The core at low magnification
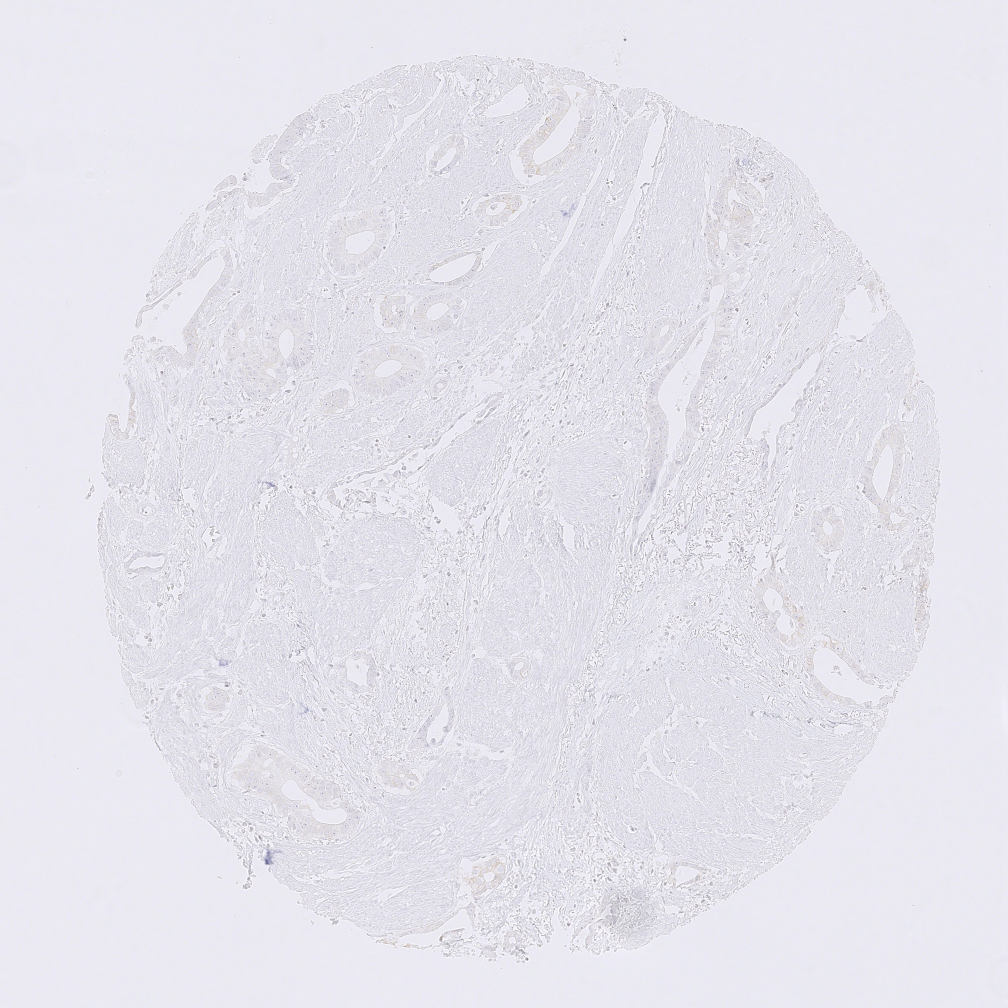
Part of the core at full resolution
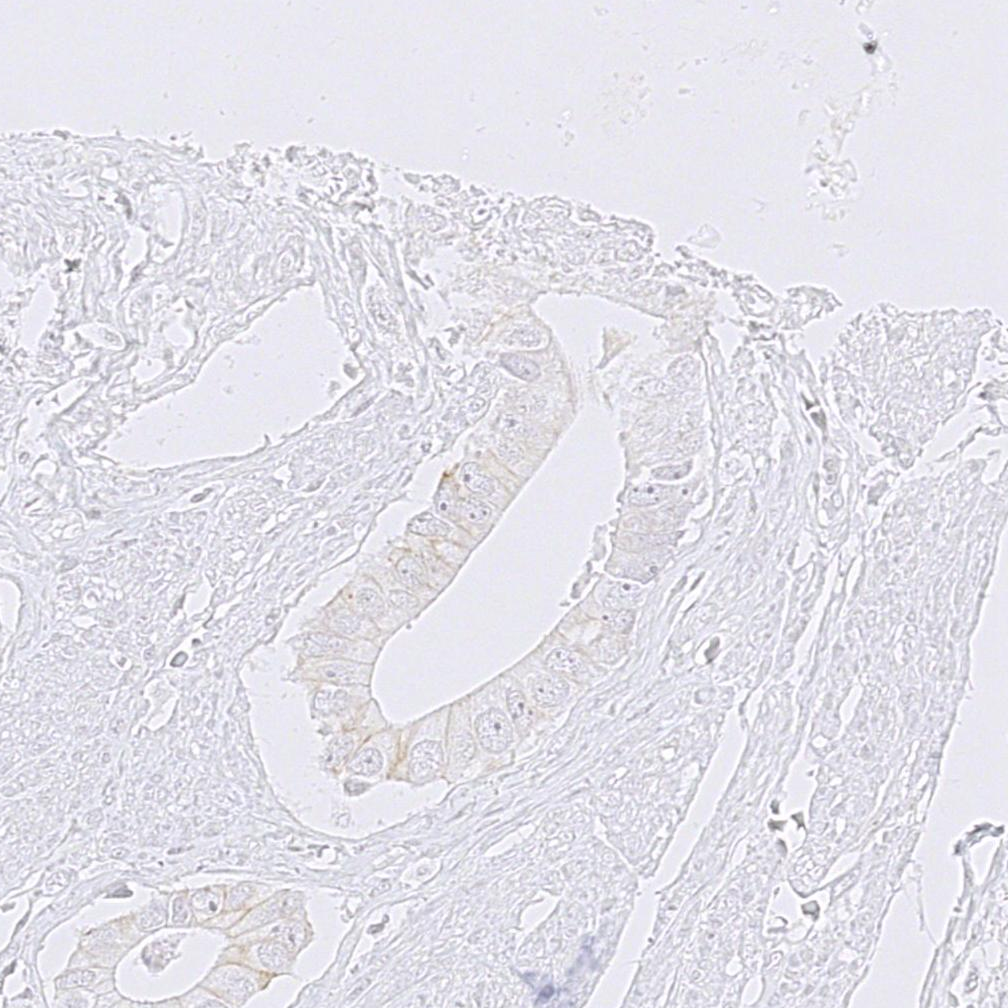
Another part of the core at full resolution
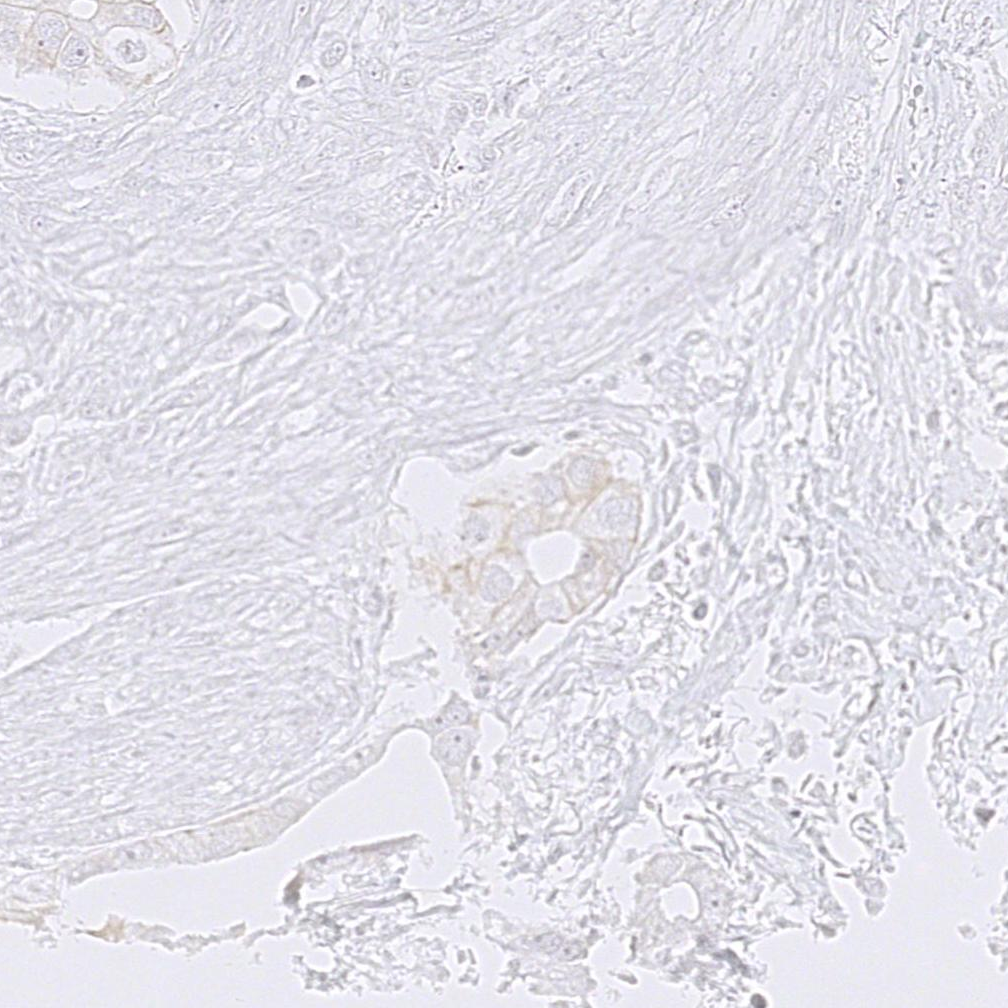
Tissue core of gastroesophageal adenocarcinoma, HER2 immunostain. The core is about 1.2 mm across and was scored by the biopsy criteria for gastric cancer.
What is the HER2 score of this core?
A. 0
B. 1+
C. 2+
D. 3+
A. 0